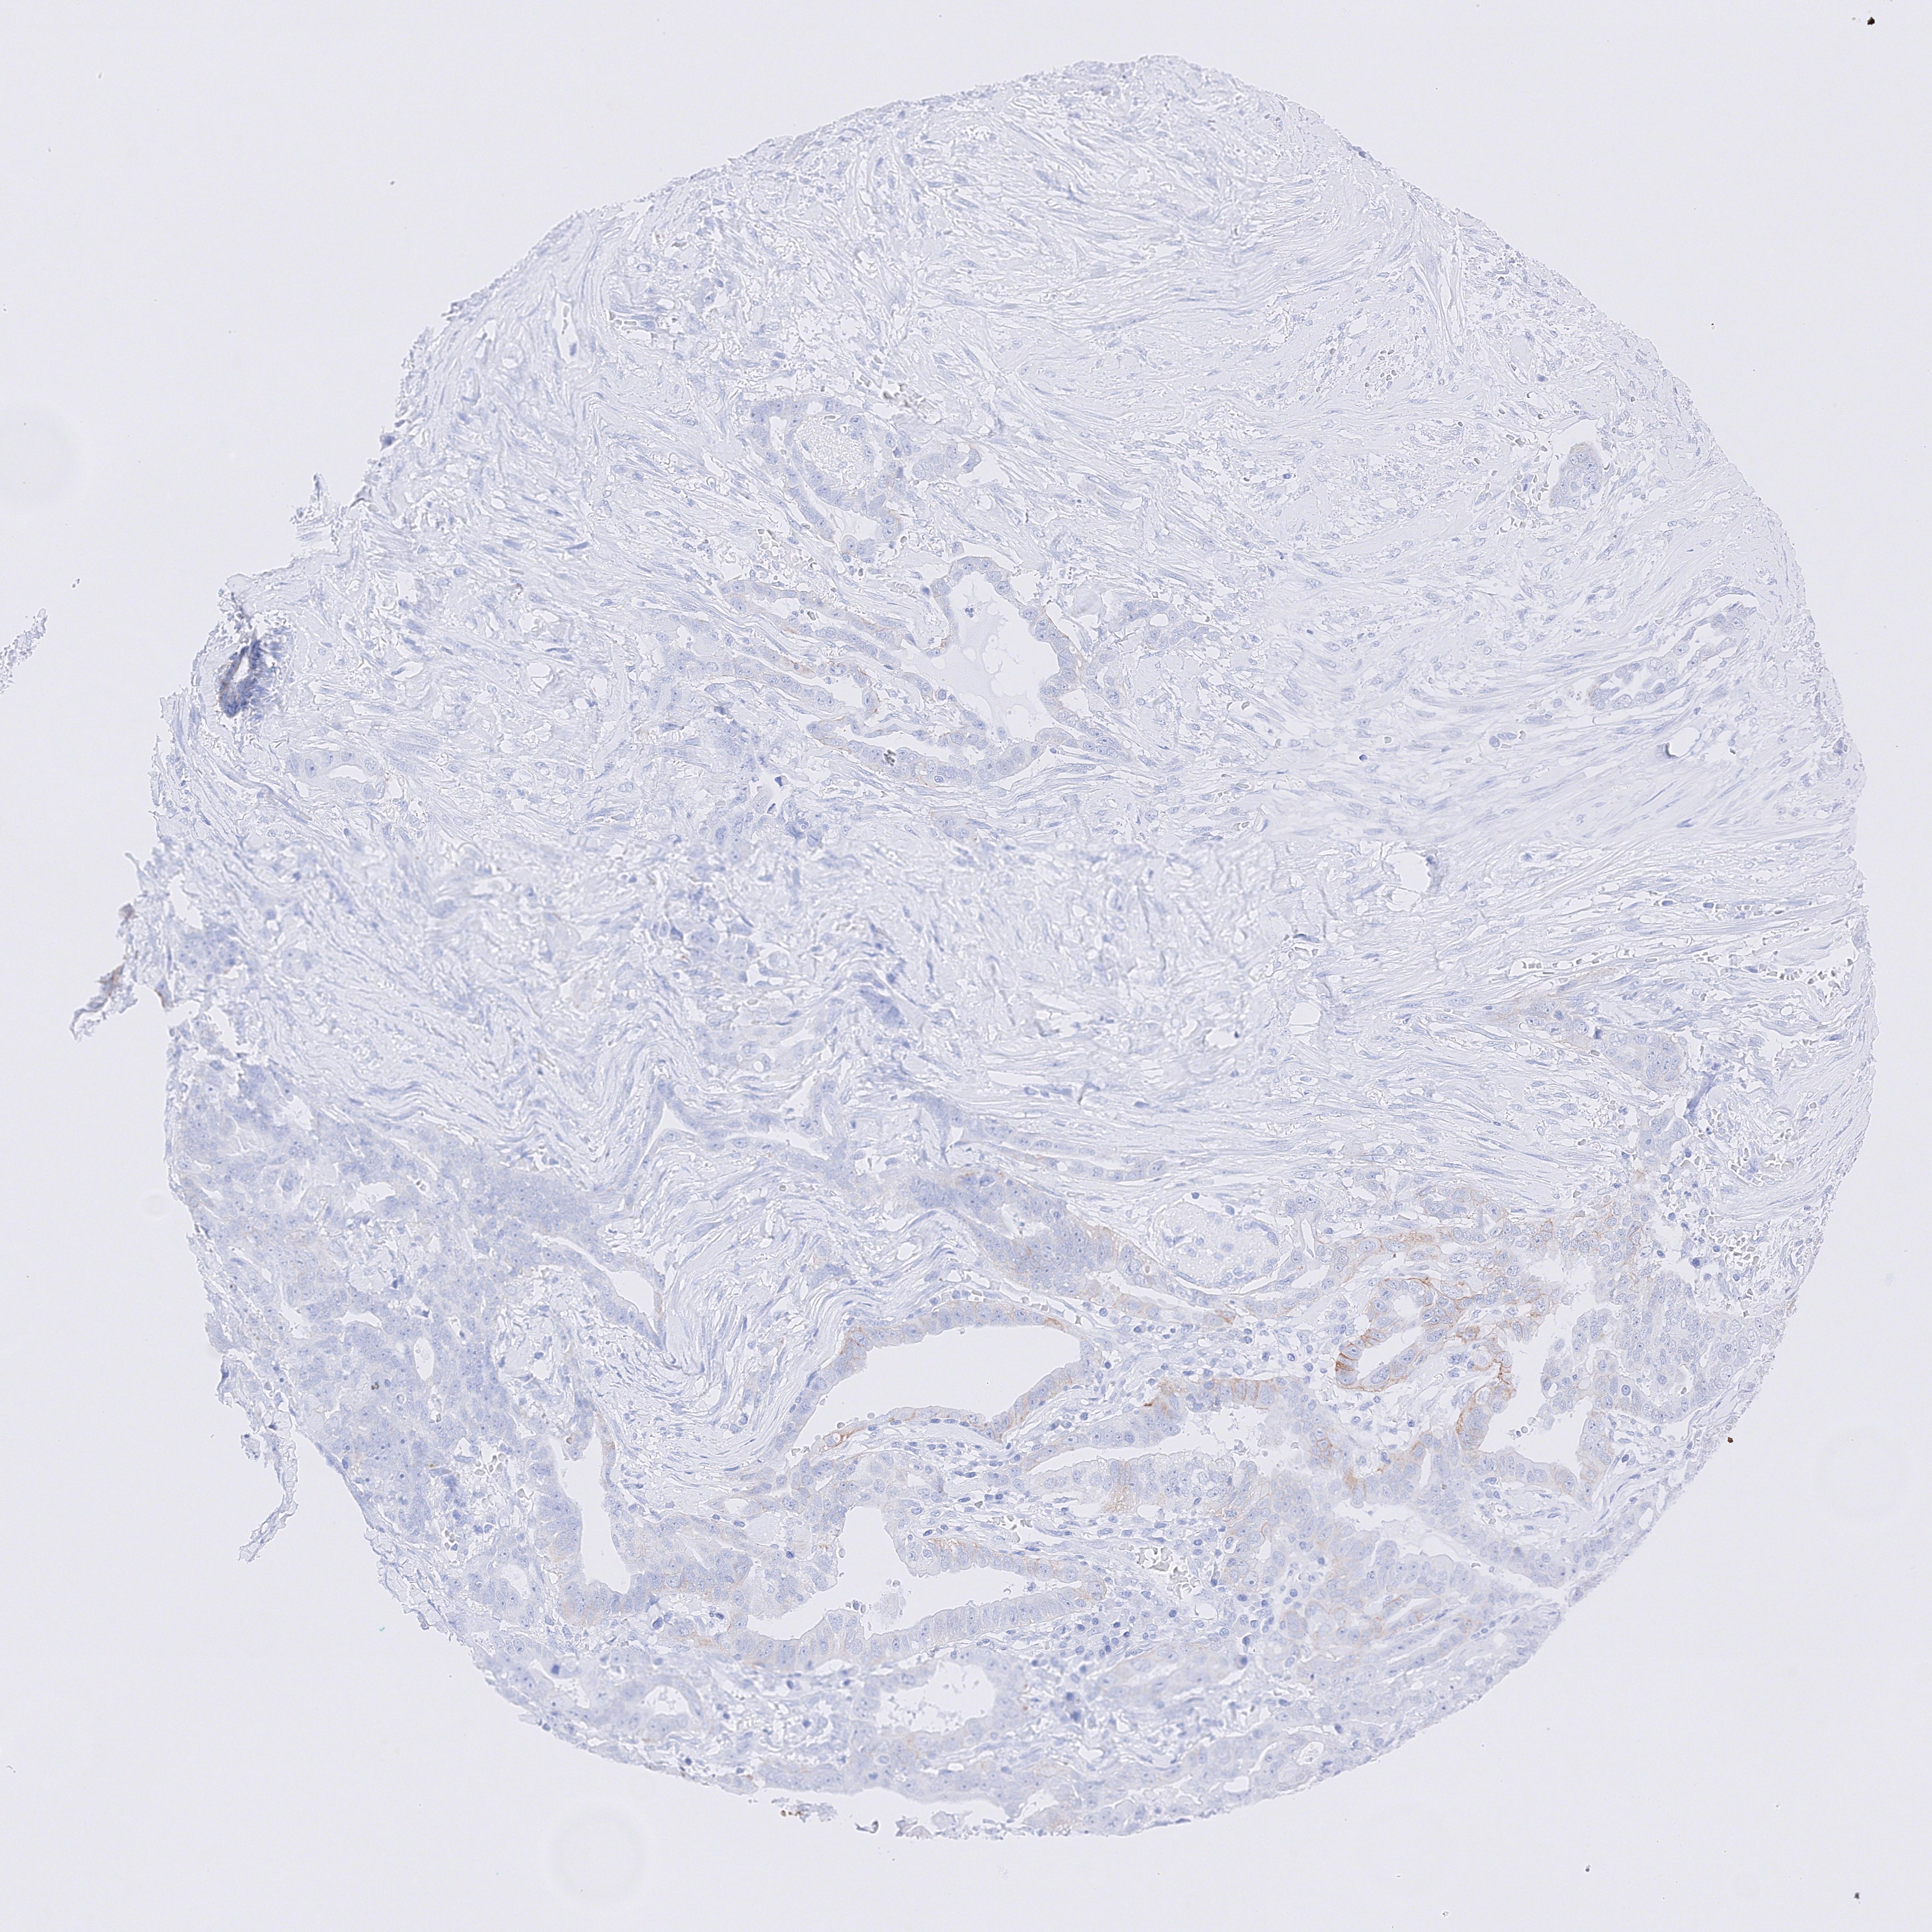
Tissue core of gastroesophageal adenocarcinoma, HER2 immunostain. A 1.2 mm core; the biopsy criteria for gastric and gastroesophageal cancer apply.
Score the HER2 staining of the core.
Equivocal for HER2 by immunohistochemistry (score 2+).
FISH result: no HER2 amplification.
IHC 2+ with this result gives a final HER2 status of negative.